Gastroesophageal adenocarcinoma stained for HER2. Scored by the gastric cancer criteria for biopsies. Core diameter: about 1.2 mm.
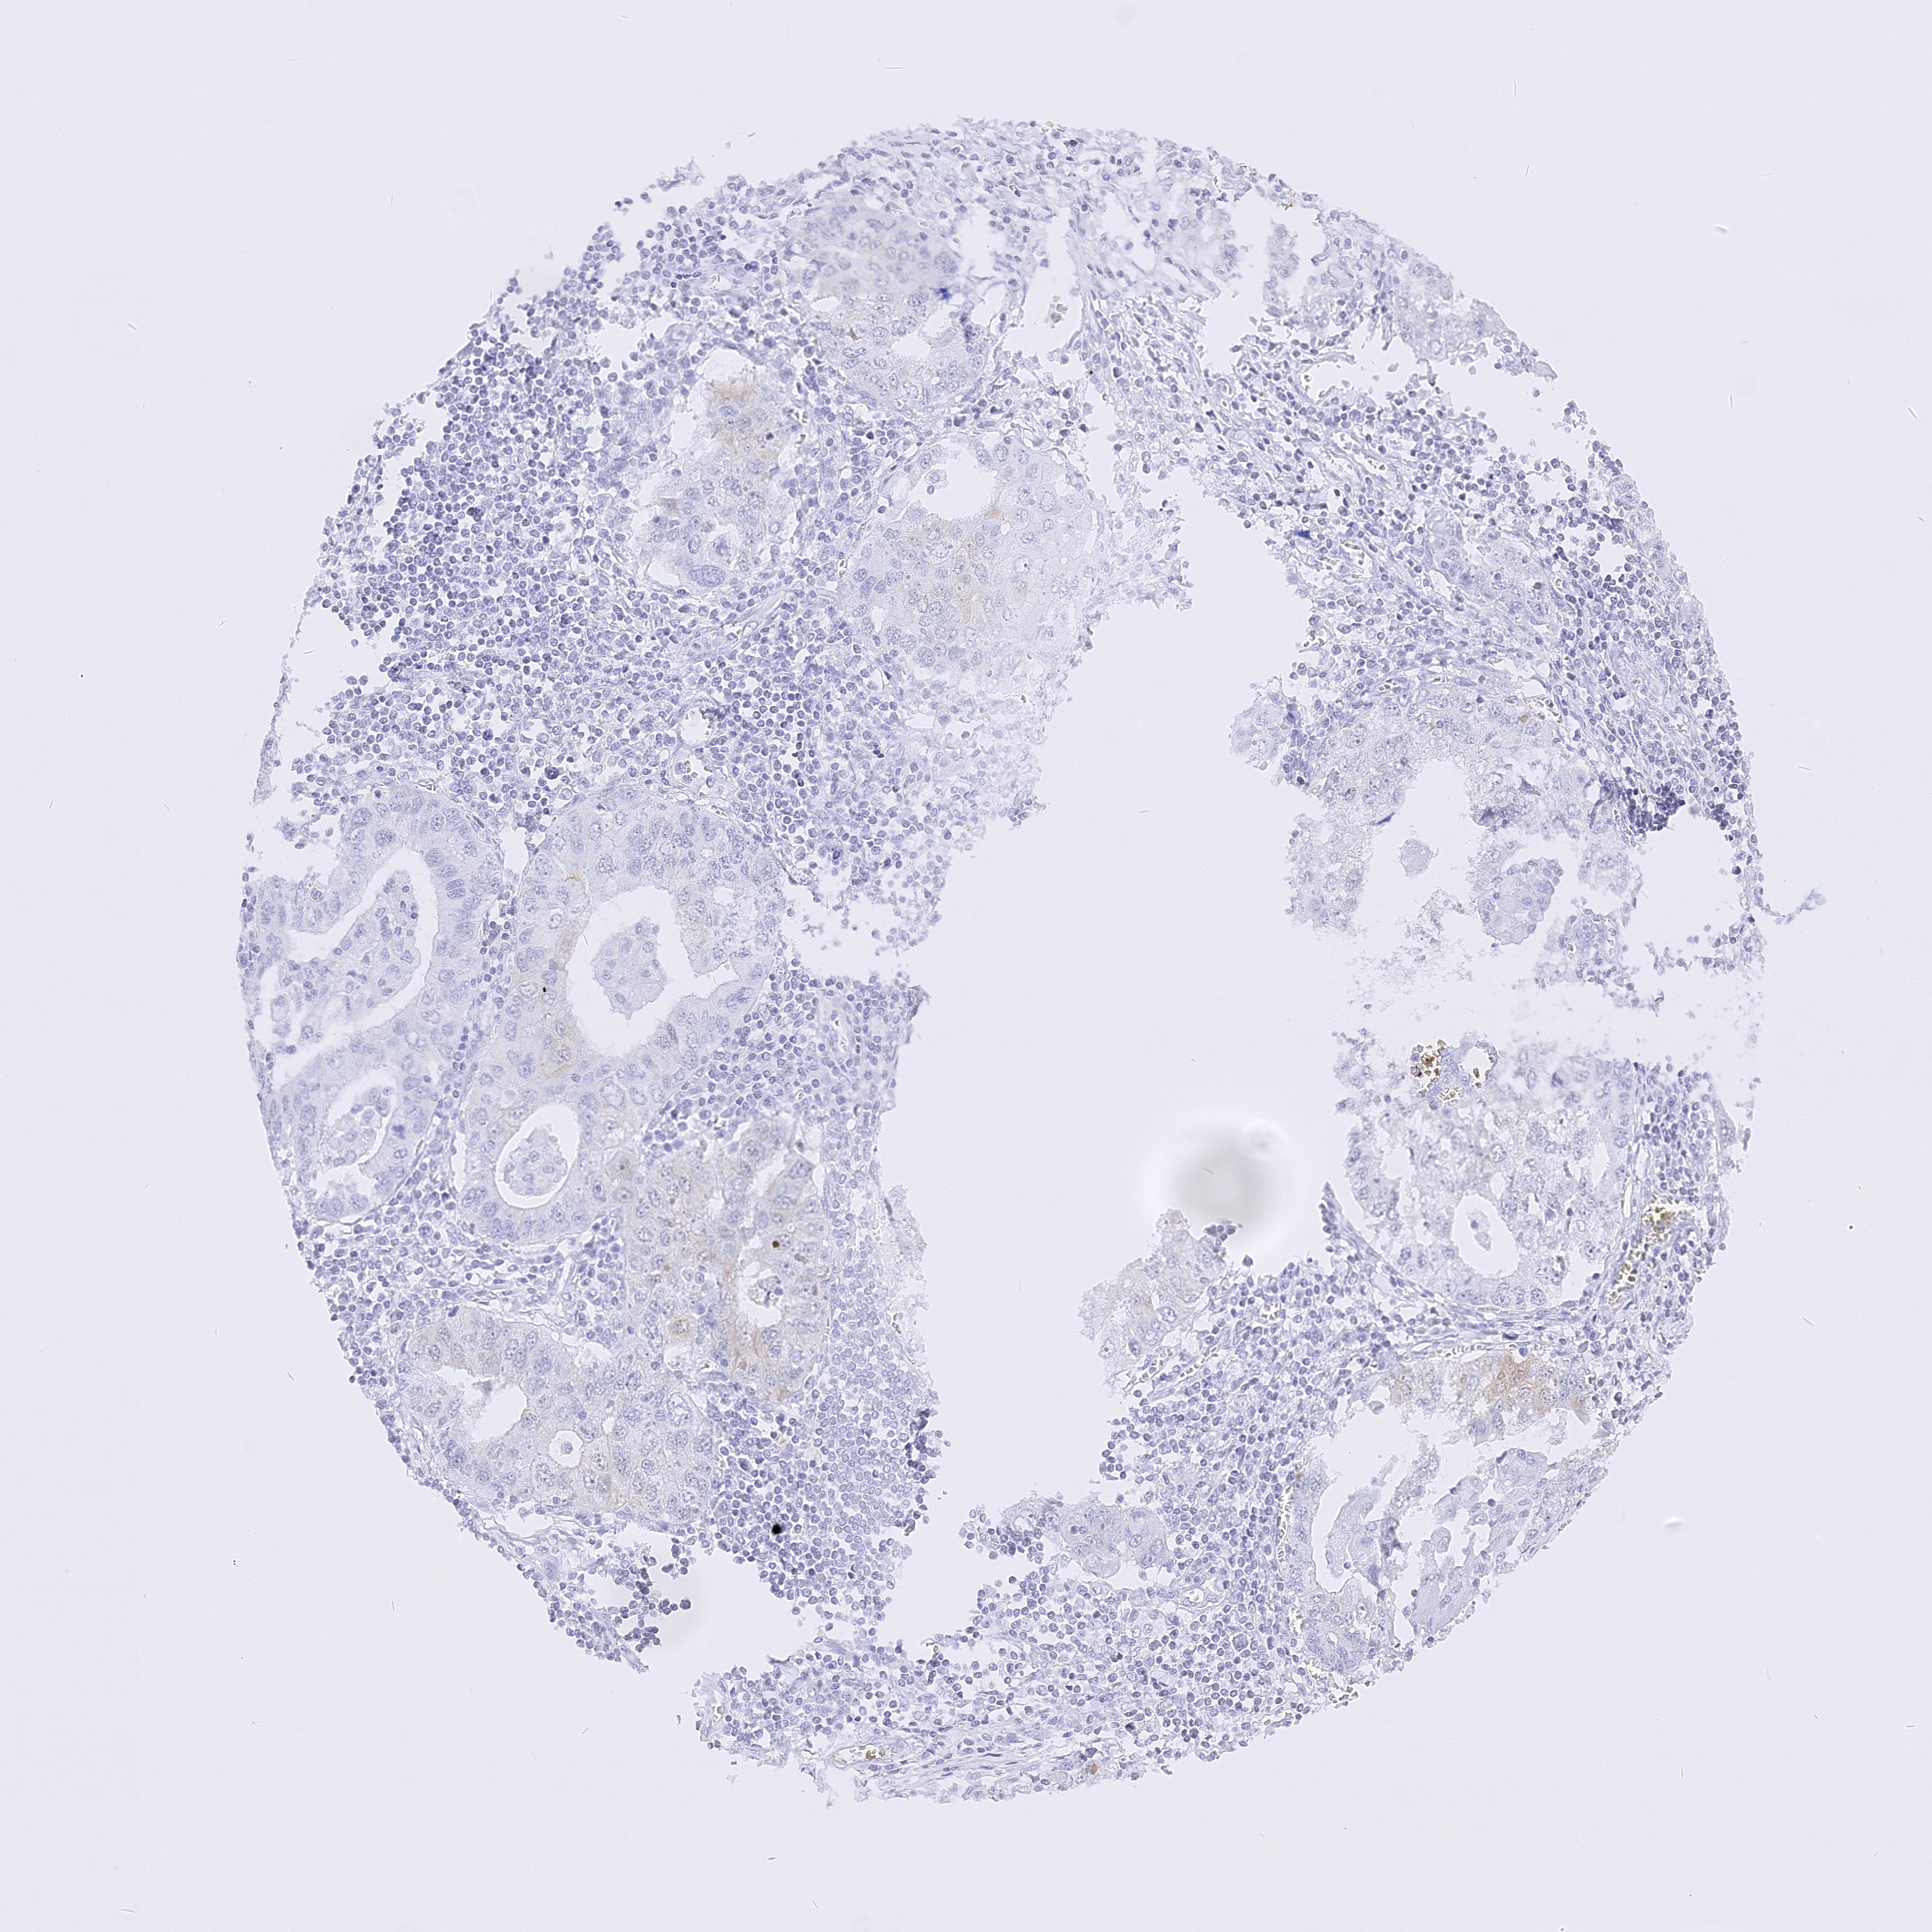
Score 0, which is negative.